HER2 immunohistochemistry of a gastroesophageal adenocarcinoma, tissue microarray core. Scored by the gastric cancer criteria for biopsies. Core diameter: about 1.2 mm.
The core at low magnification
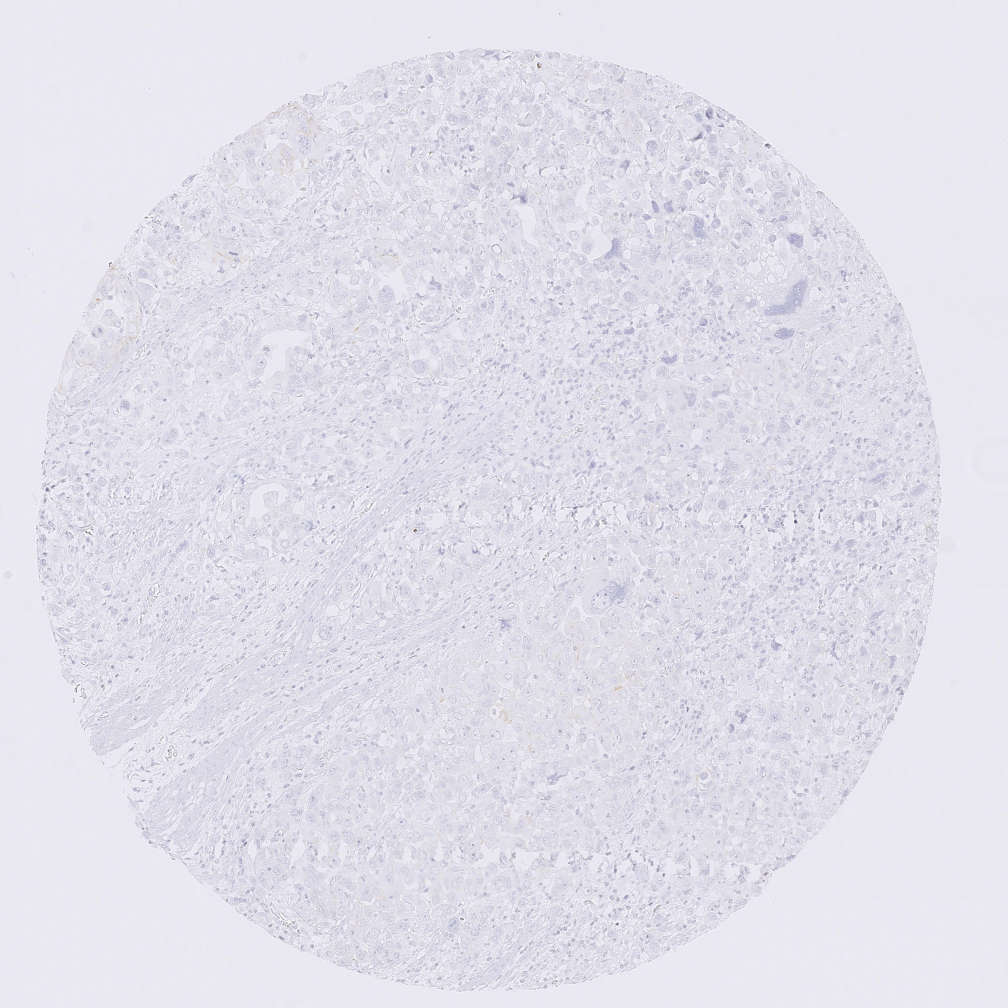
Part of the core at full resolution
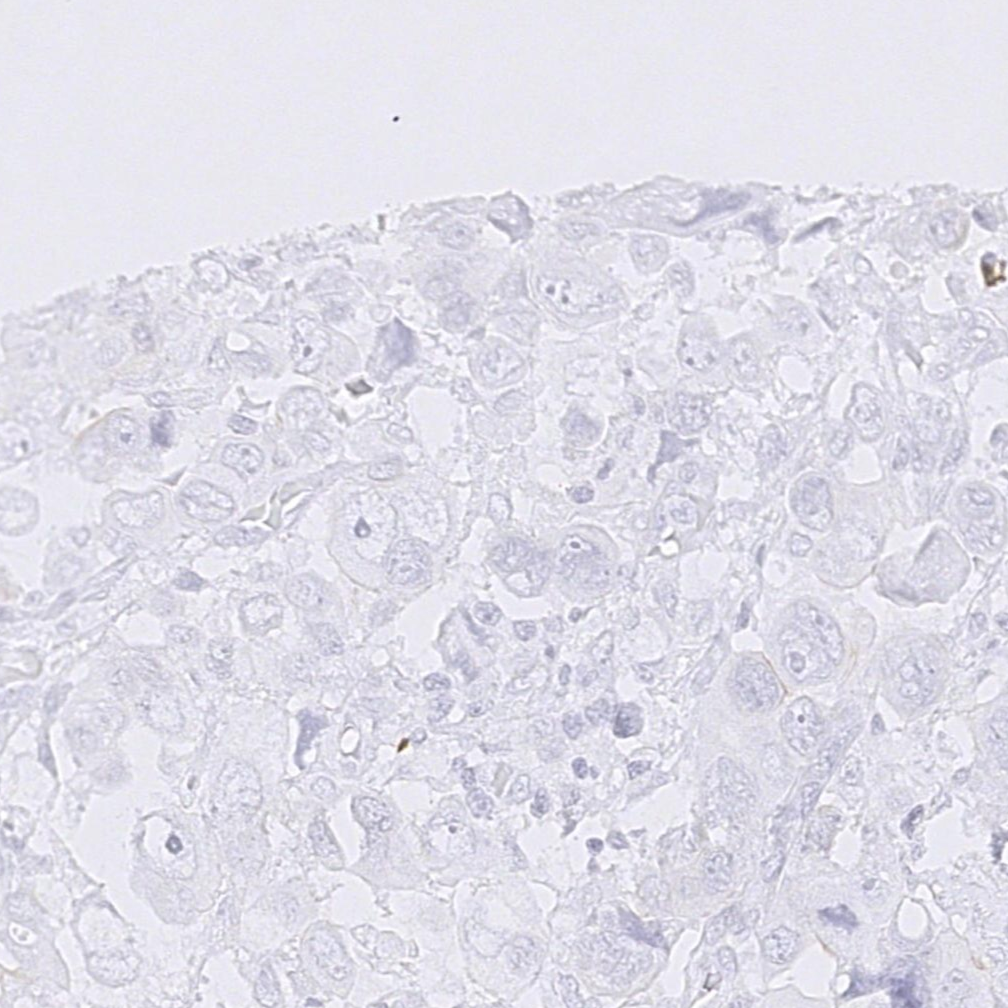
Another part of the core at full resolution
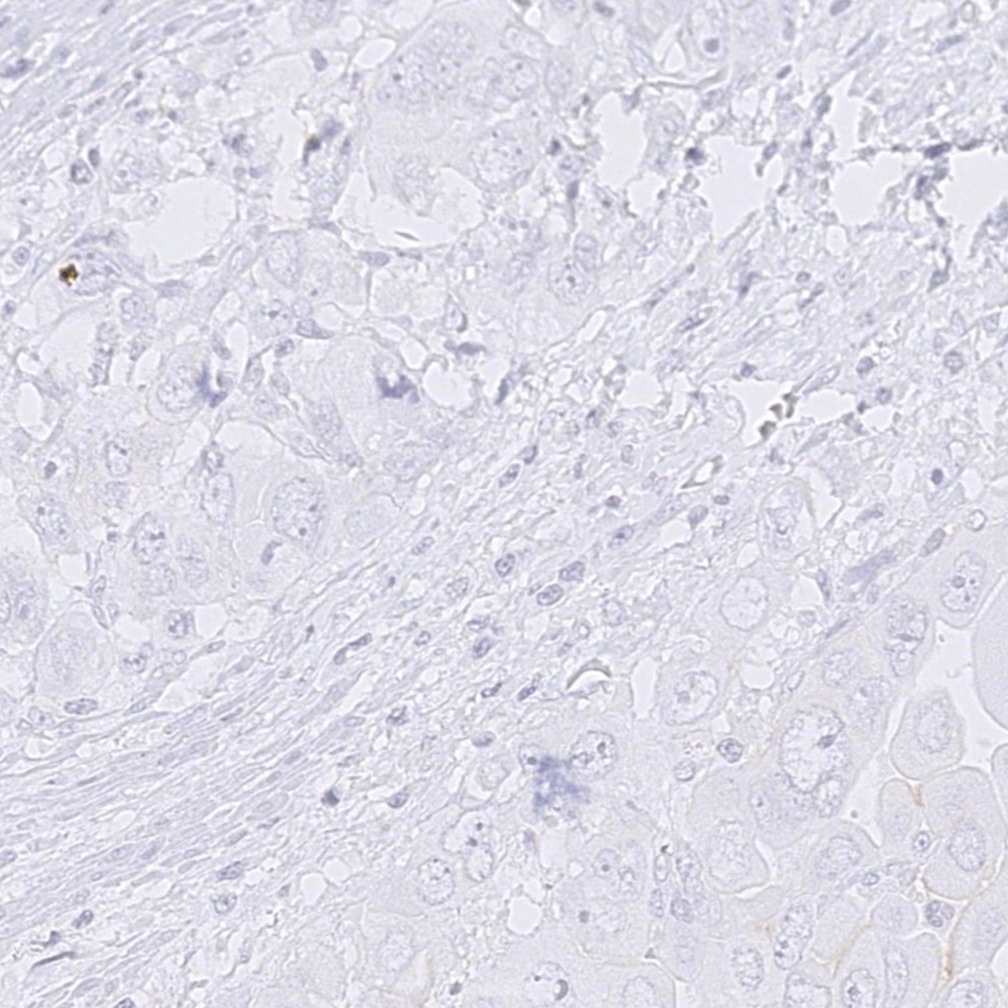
HER2 score: 0
Interpretation: negative